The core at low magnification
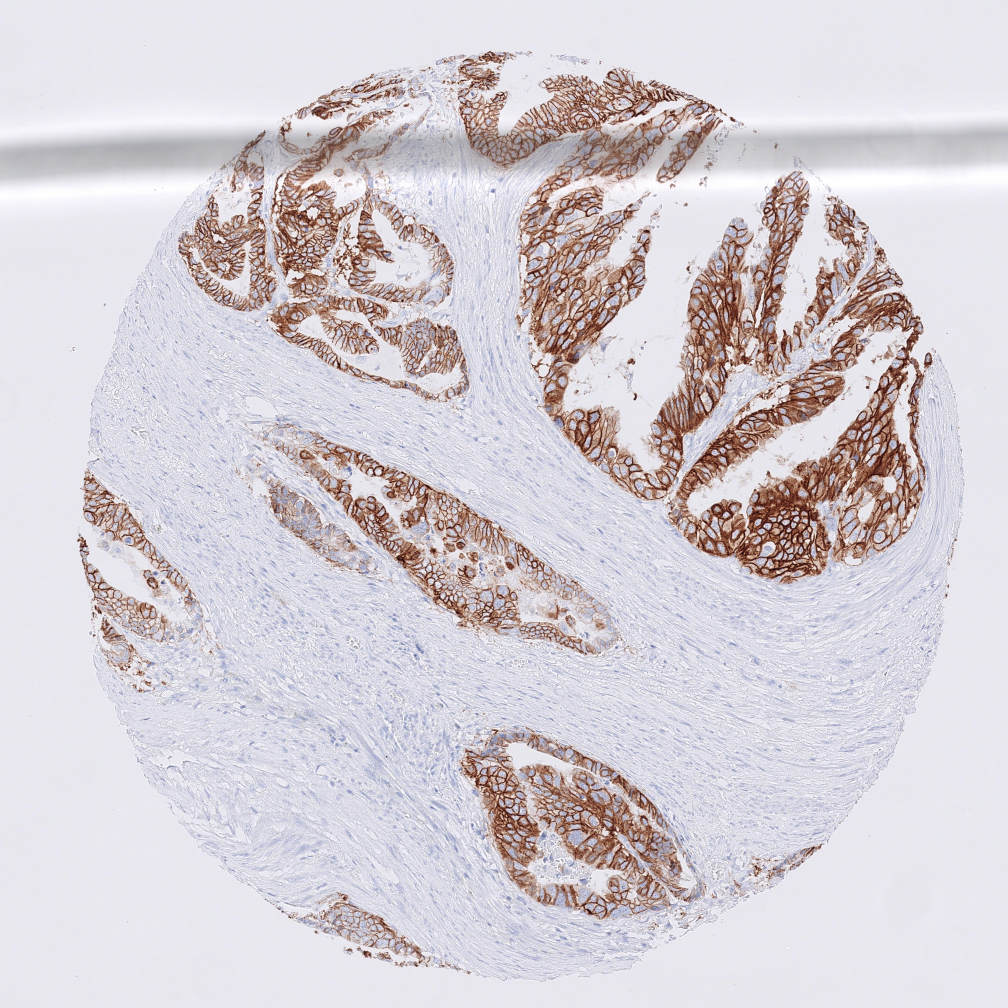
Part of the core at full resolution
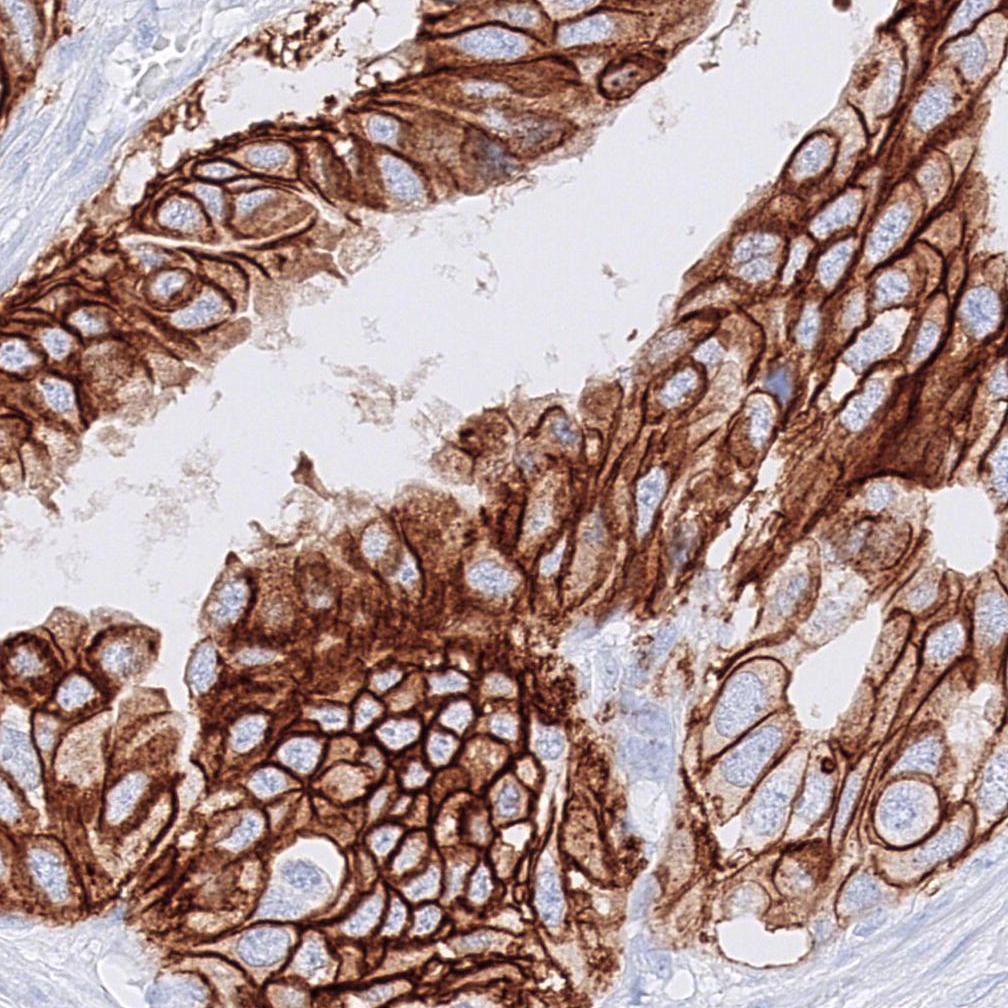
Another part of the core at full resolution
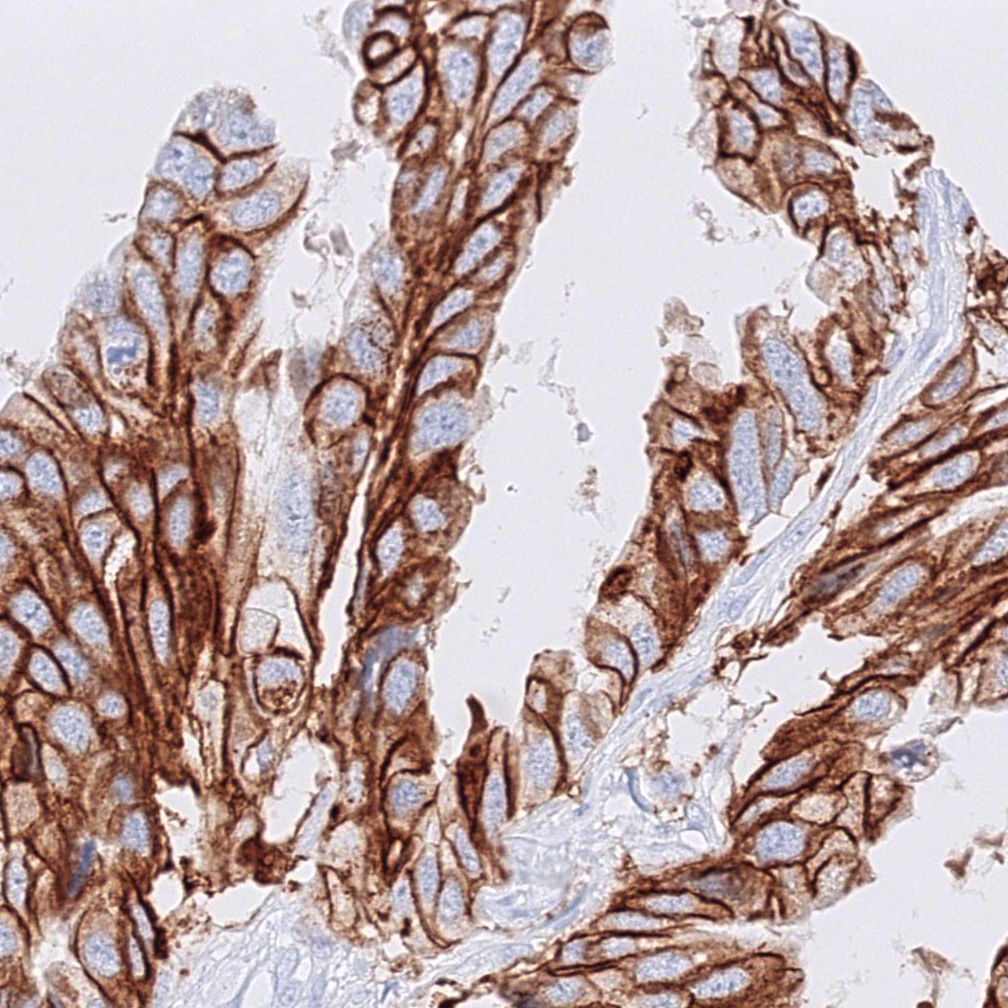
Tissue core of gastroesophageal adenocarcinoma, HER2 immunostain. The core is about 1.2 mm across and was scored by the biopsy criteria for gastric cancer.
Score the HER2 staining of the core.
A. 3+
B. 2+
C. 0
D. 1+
A. 3+